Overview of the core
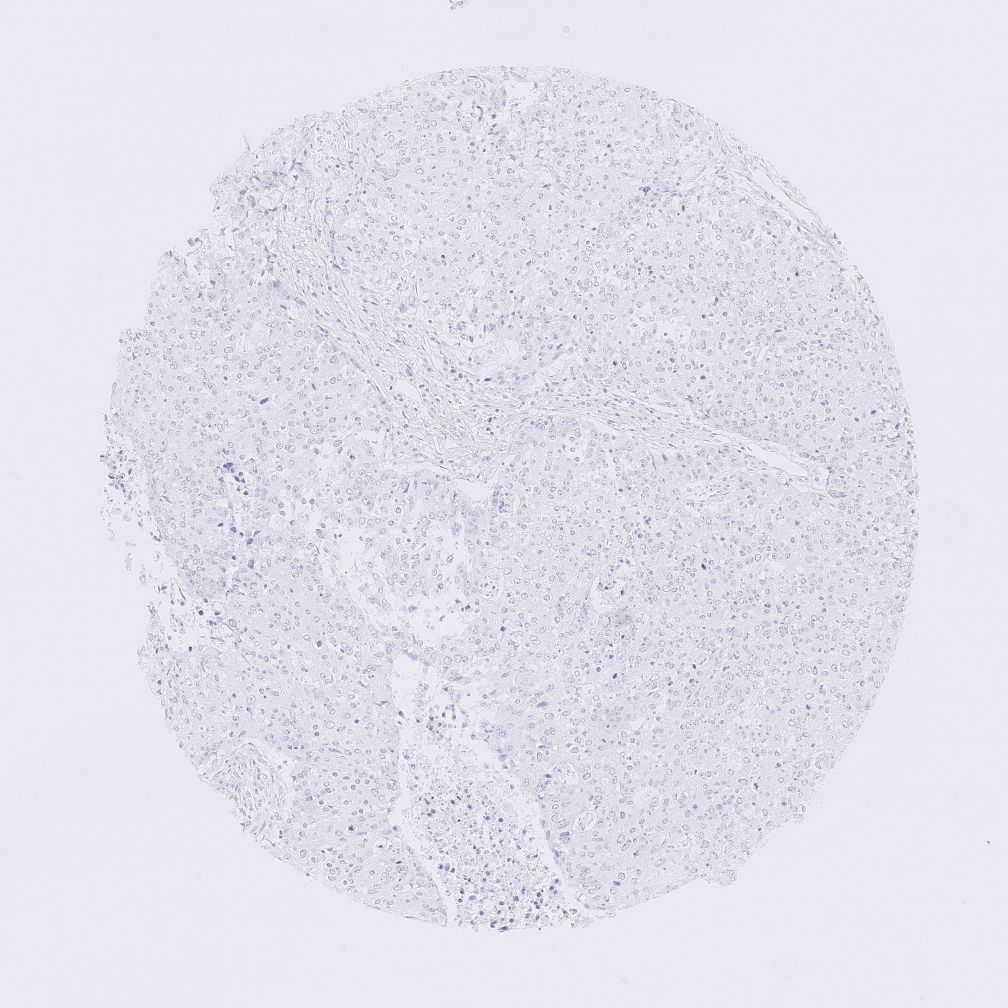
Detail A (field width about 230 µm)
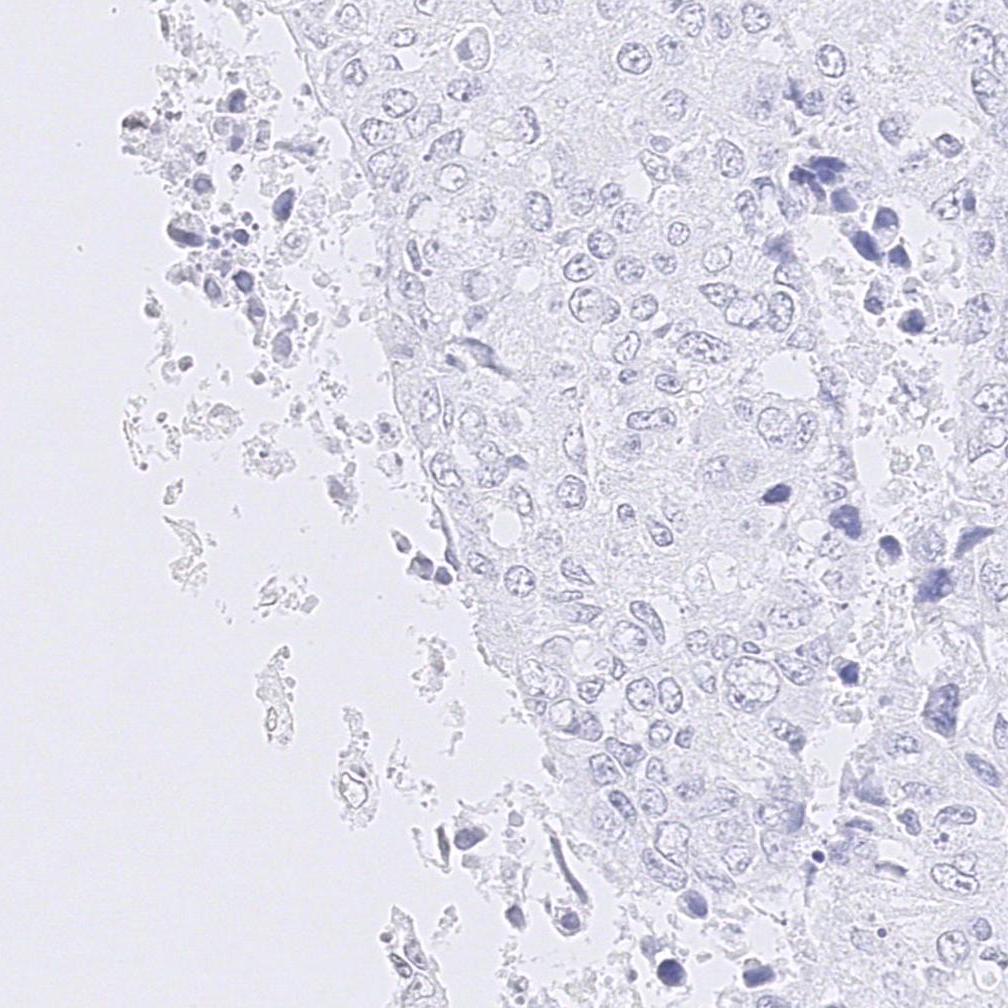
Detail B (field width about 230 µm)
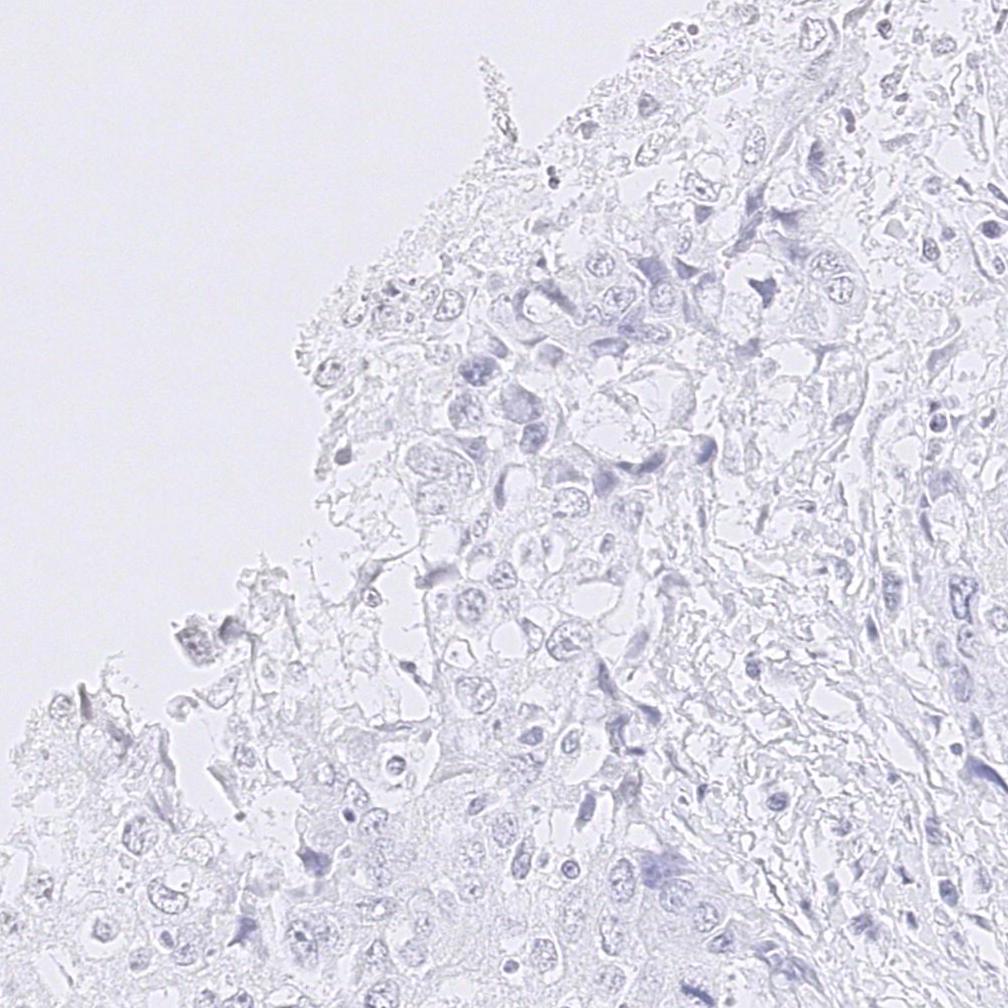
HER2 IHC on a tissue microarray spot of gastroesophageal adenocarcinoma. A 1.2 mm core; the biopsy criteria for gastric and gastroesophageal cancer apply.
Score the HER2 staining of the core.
HER2 IHC score 0, negative.